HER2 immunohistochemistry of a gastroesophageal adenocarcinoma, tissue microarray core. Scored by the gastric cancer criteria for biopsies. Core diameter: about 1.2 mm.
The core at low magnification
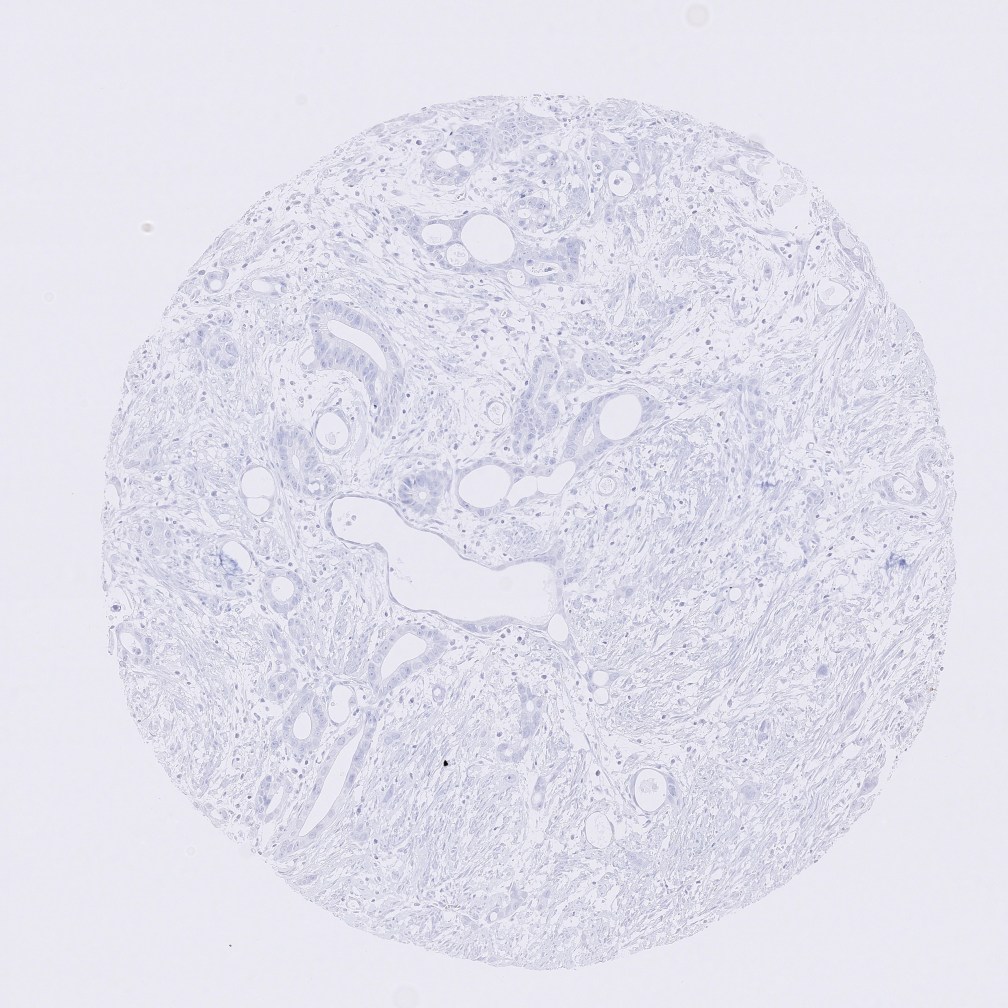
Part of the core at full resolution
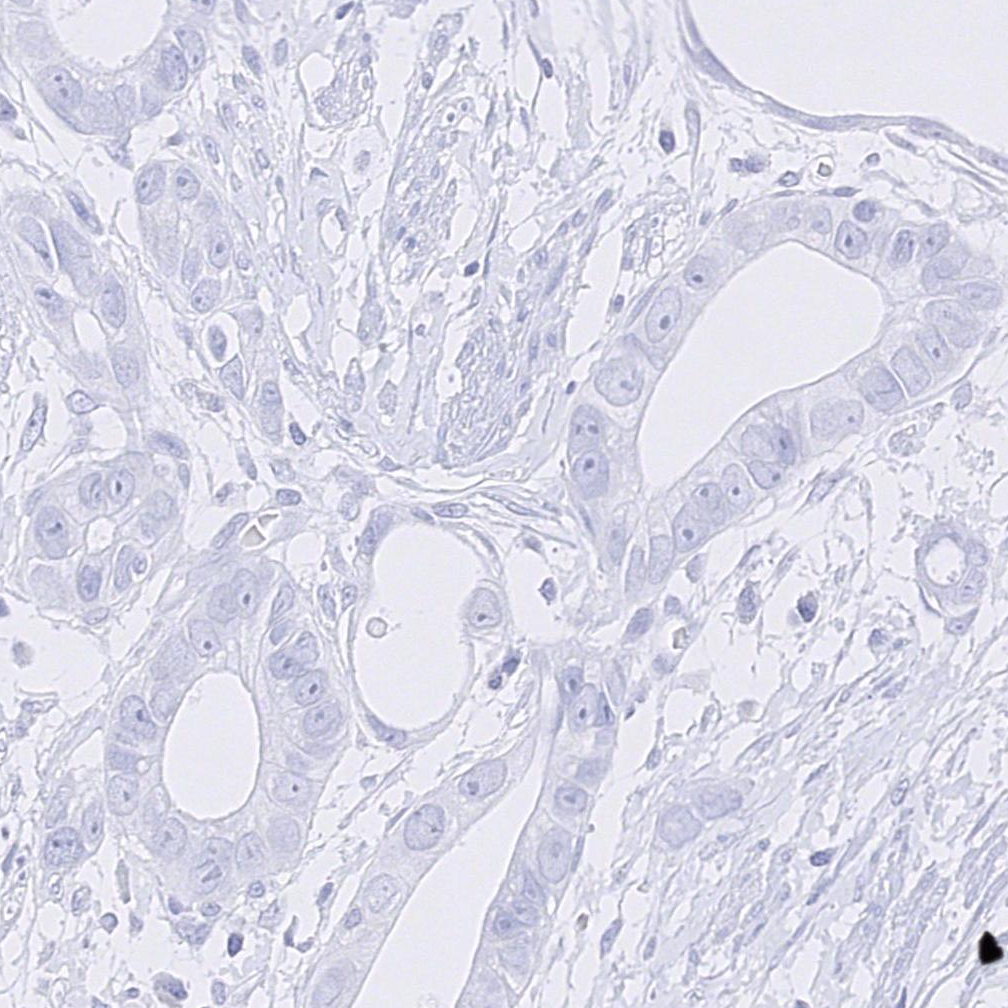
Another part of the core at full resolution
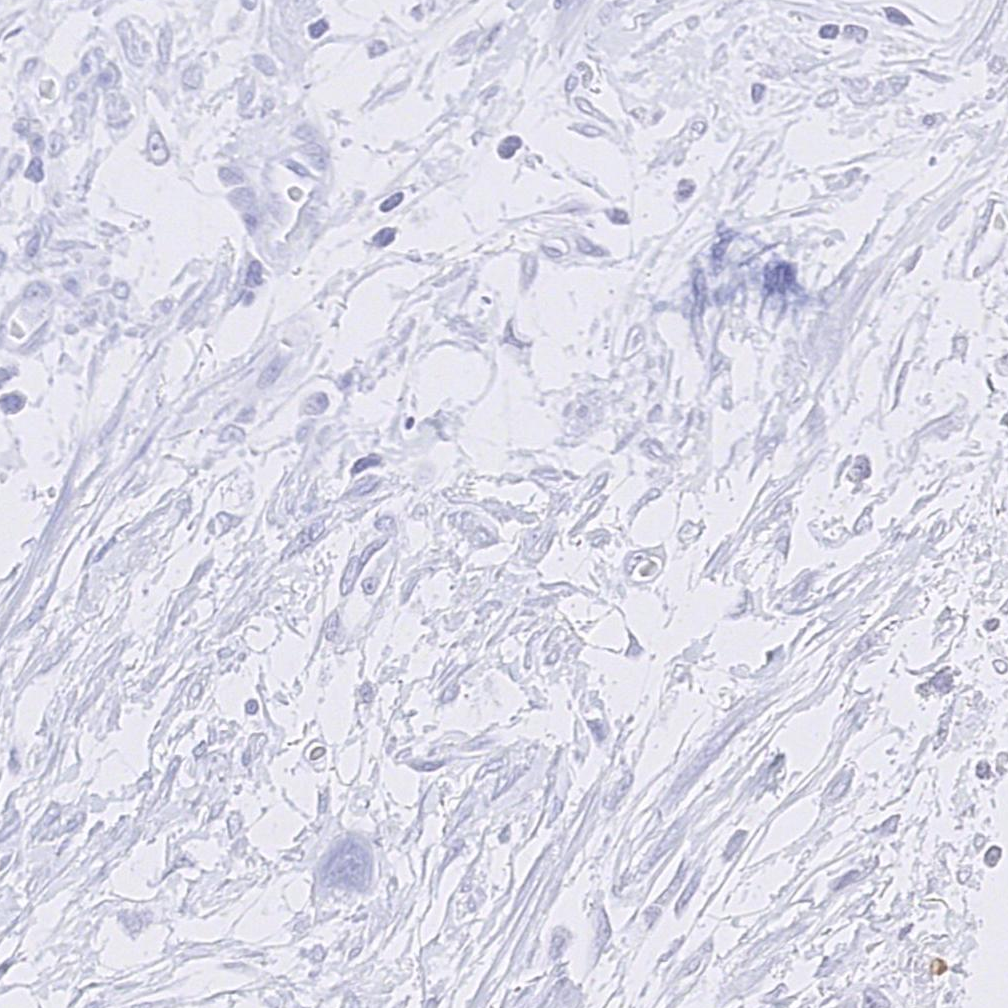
HER2 score: 0
Interpretation: negative